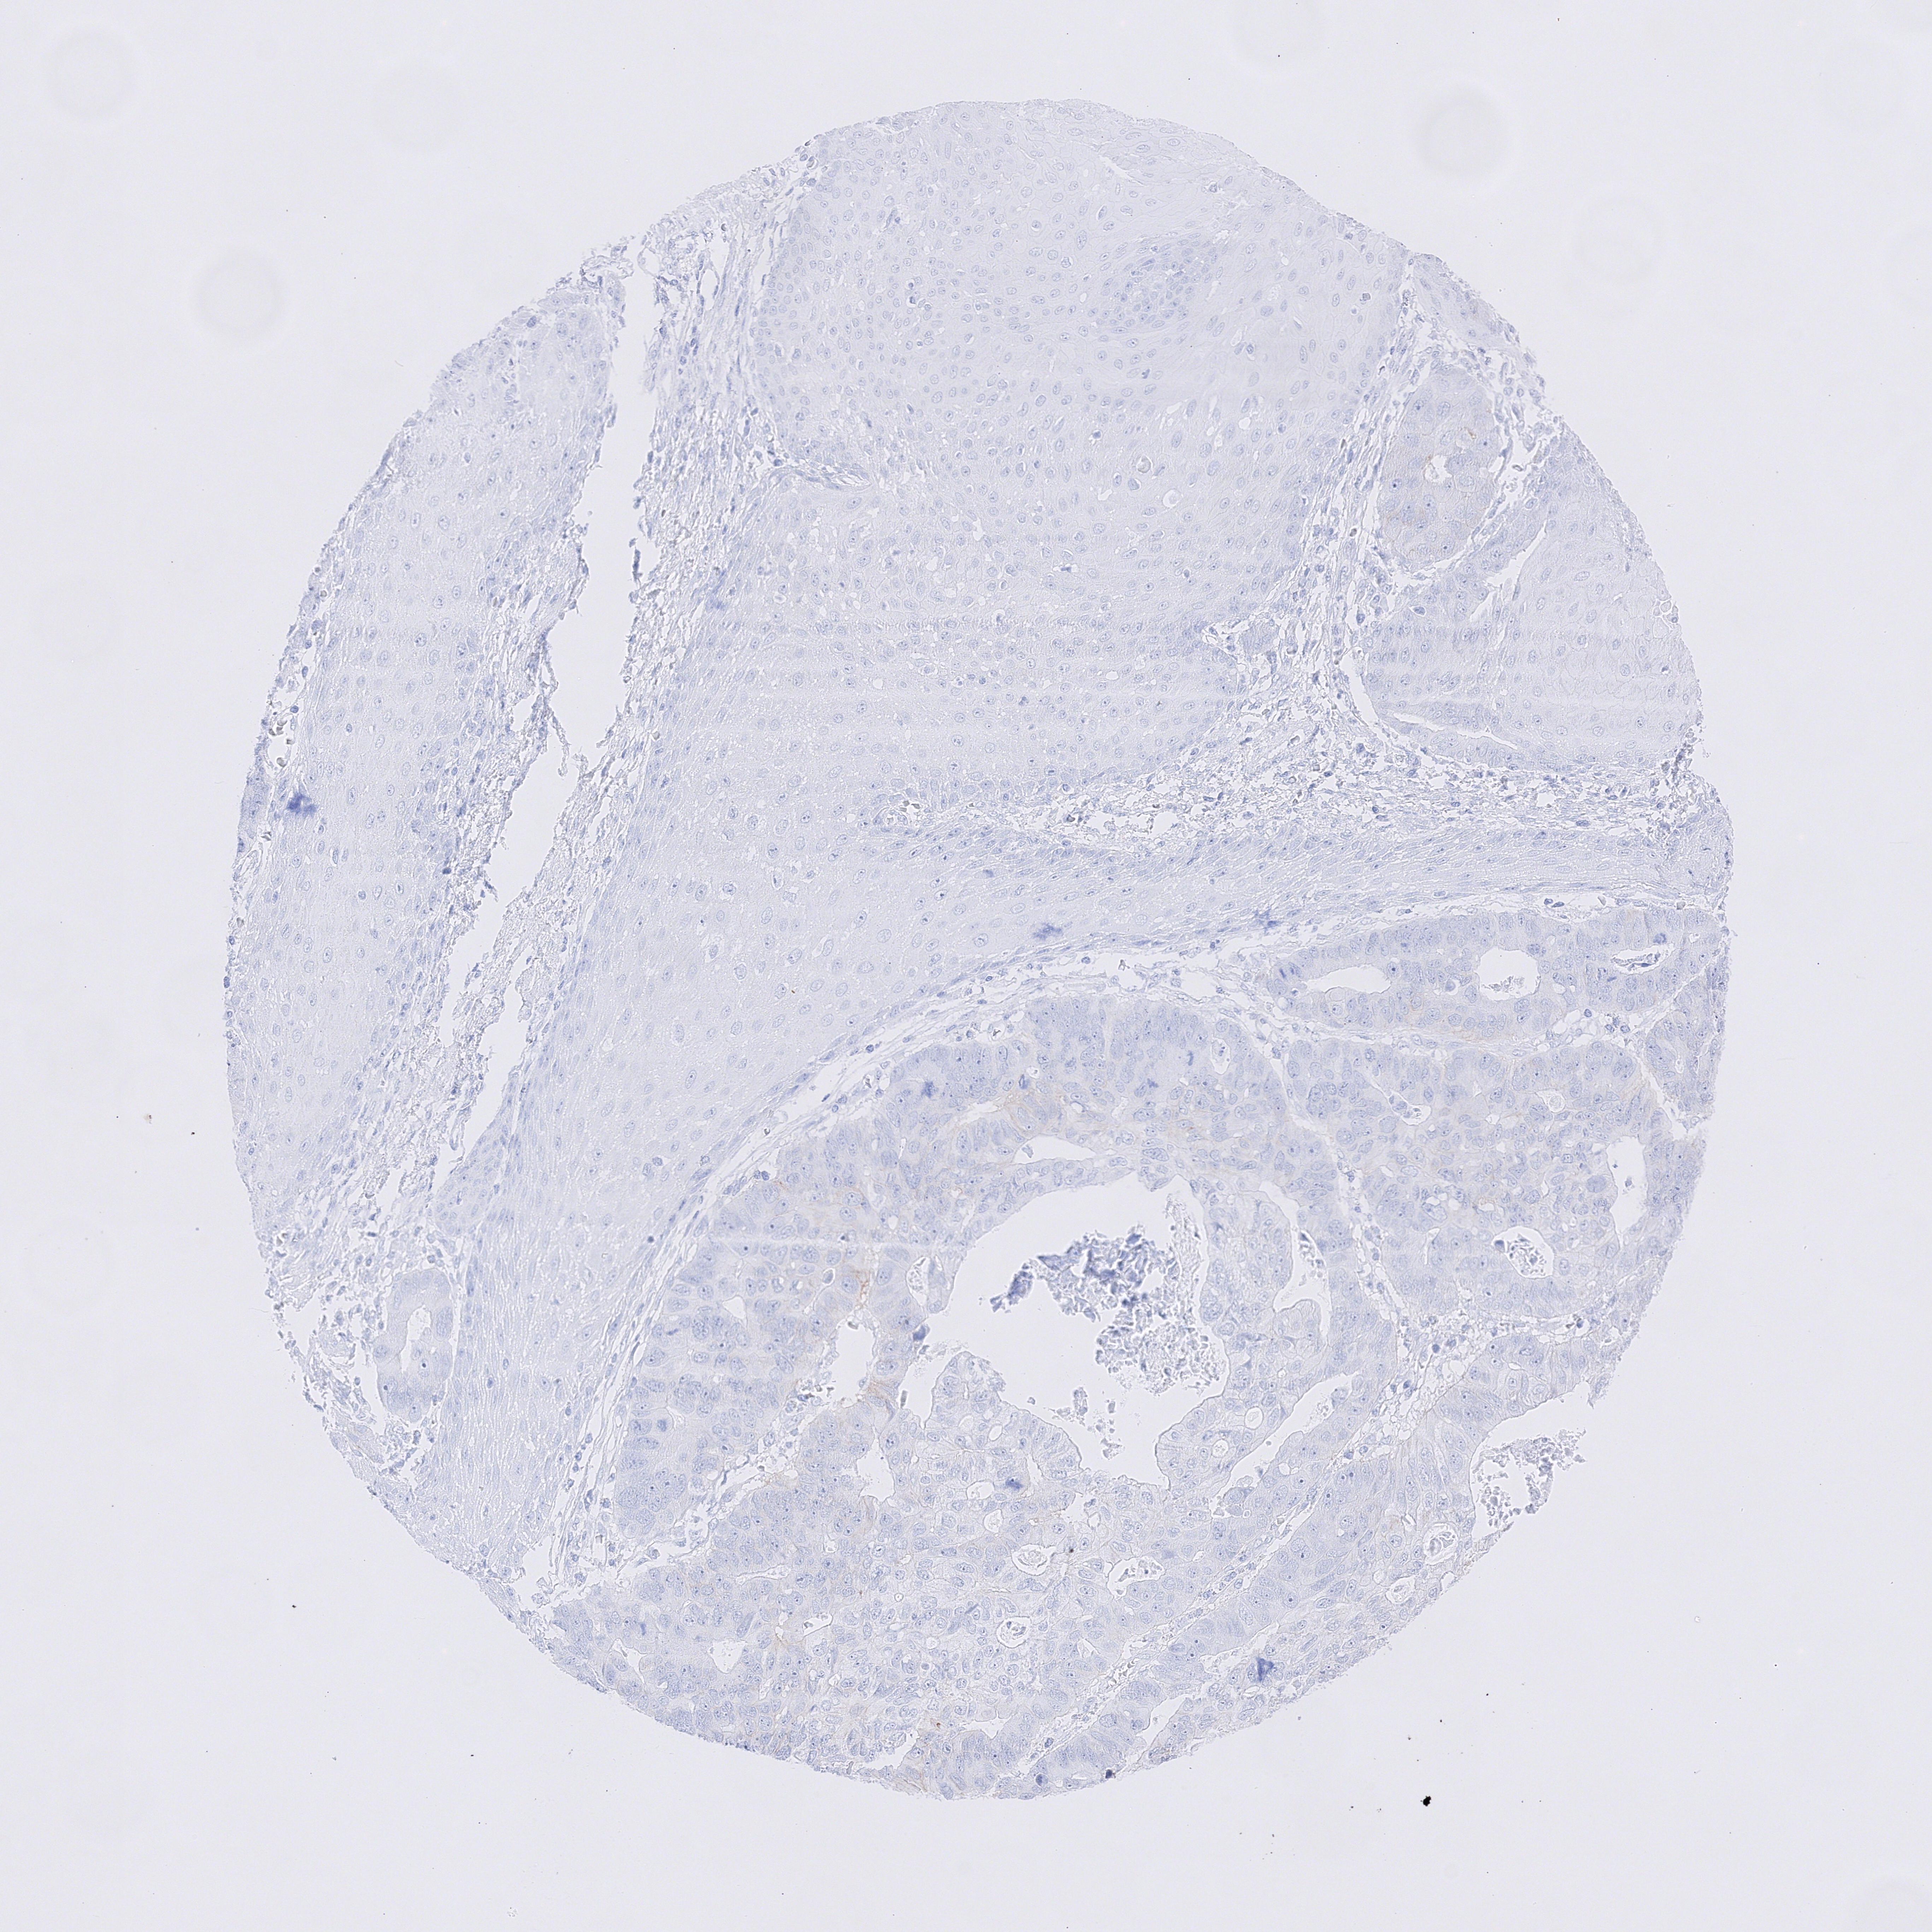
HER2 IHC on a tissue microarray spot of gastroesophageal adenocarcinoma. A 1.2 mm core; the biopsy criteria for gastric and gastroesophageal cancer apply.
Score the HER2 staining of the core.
HER2 score 1+, negative.